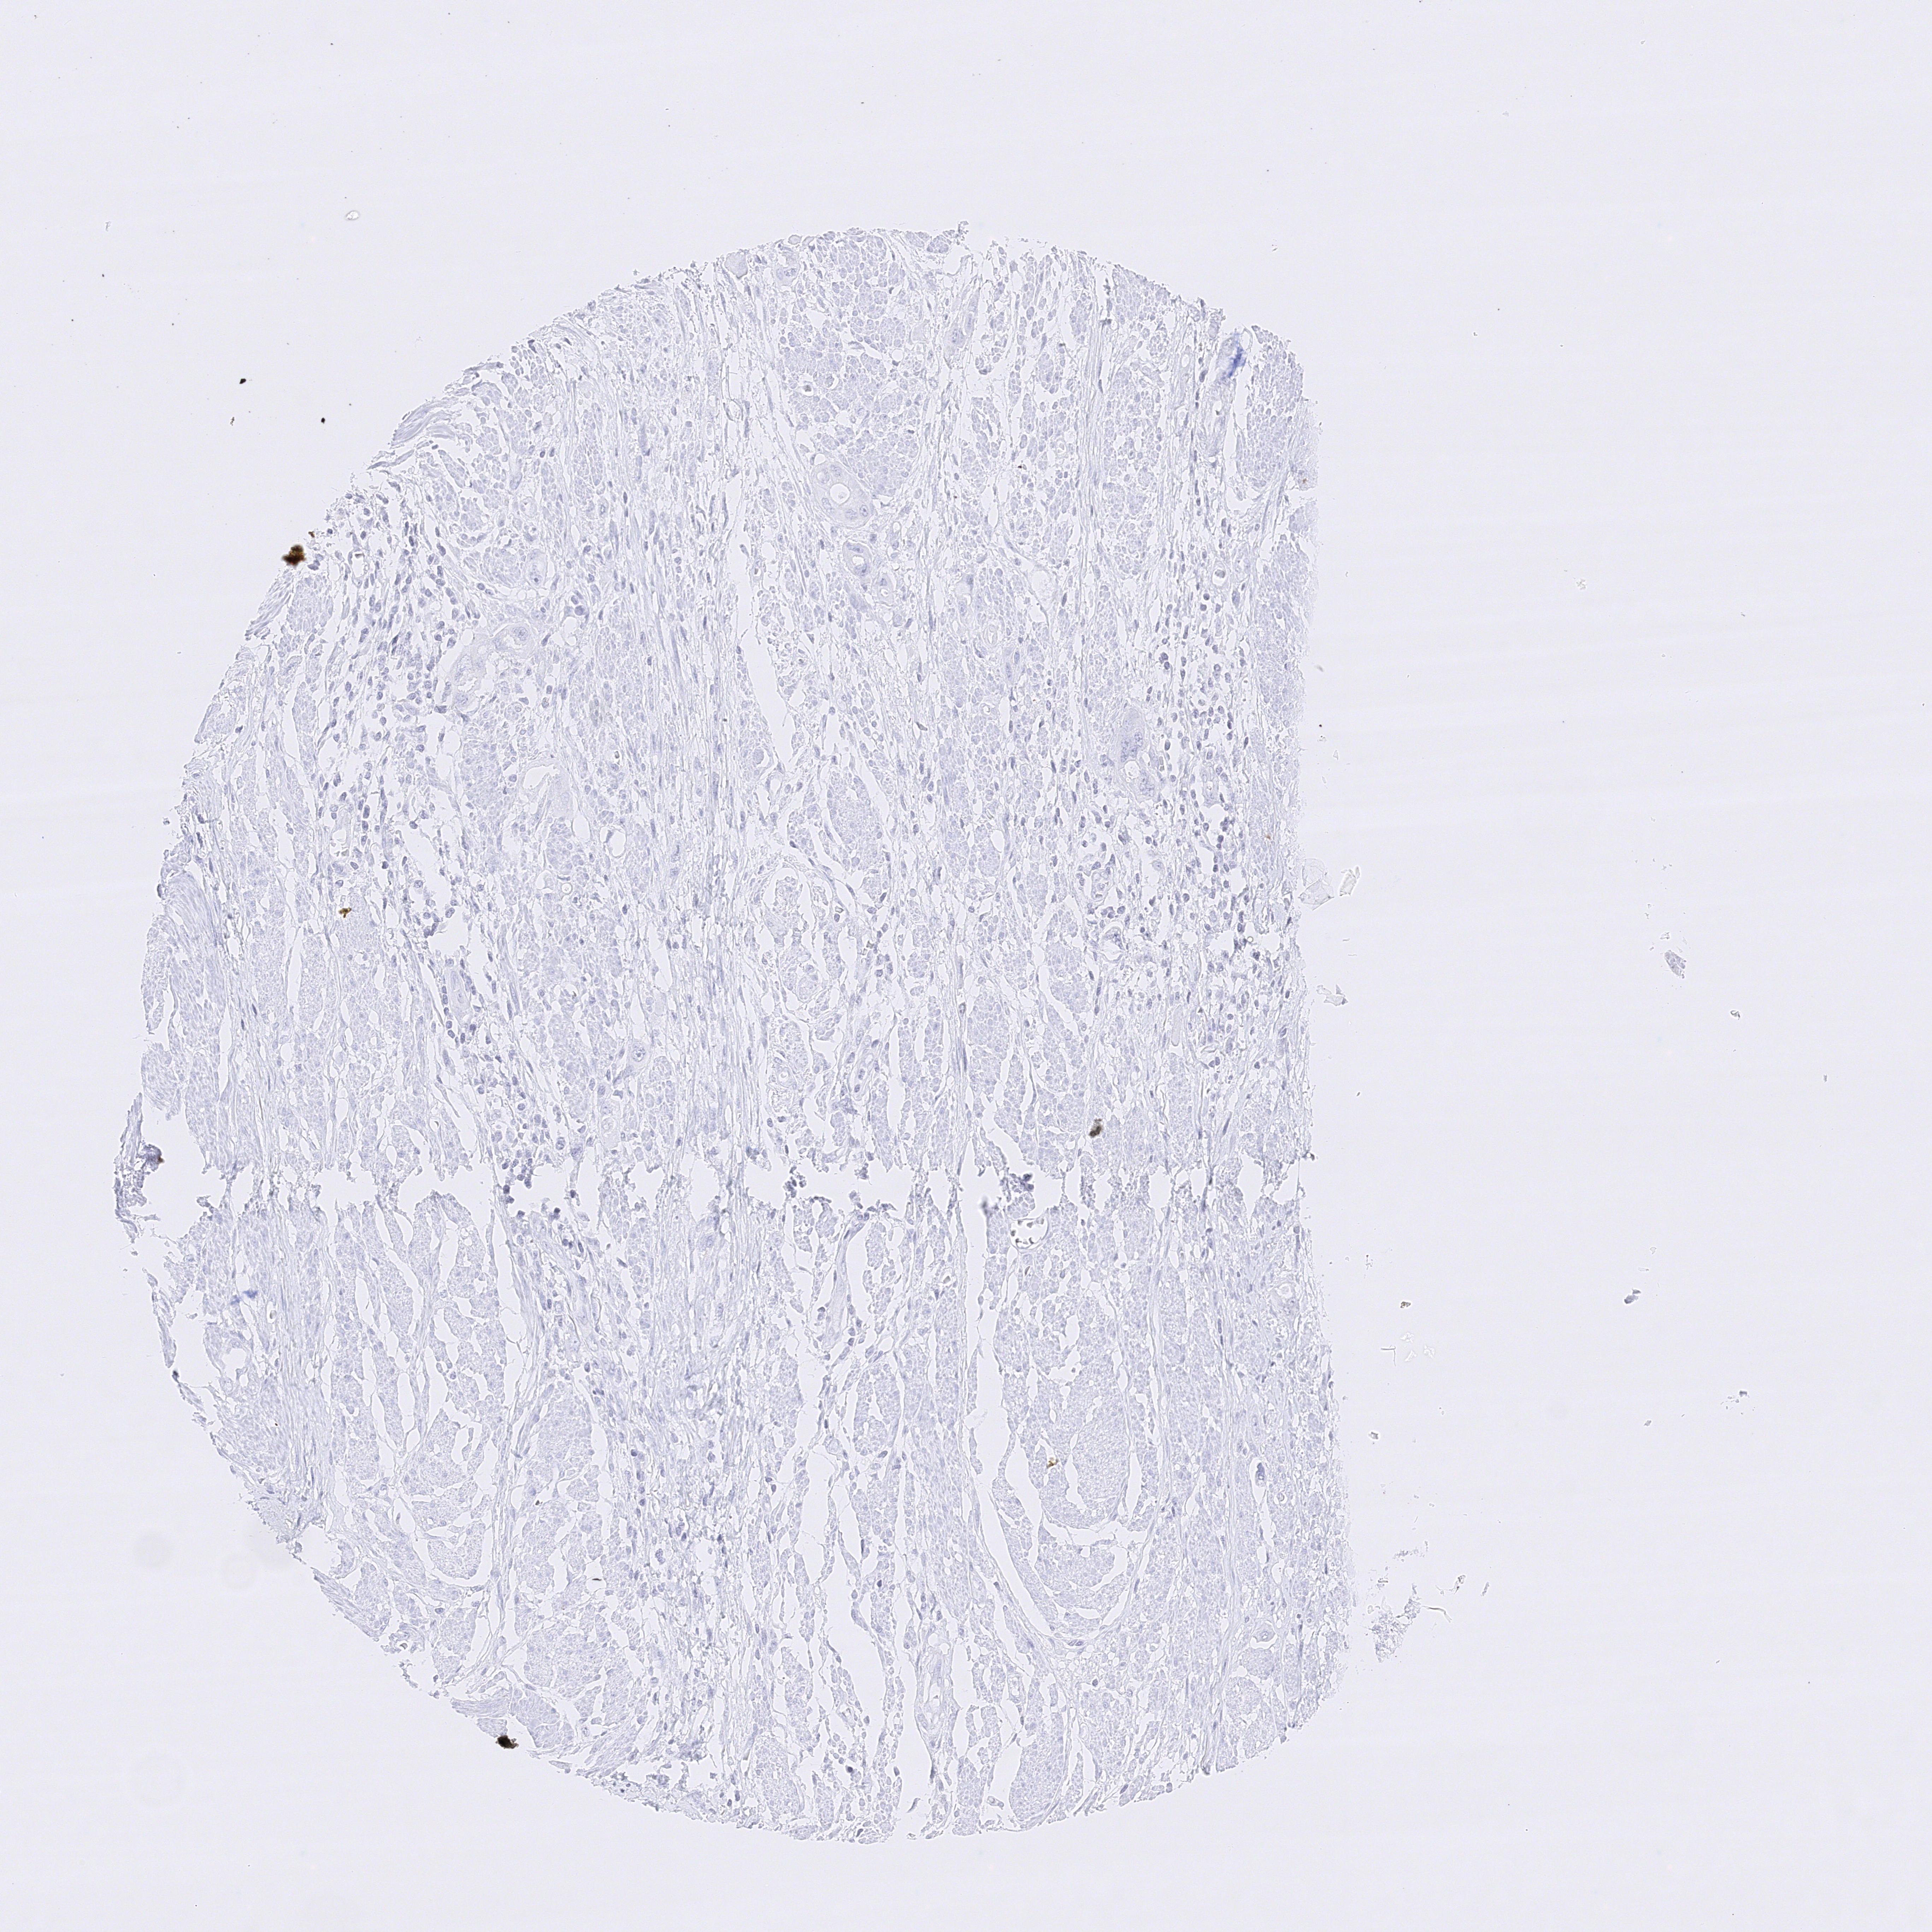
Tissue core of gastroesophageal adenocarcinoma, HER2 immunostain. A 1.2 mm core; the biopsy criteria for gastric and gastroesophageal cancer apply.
HER2 score: 0
Interpretation: negative